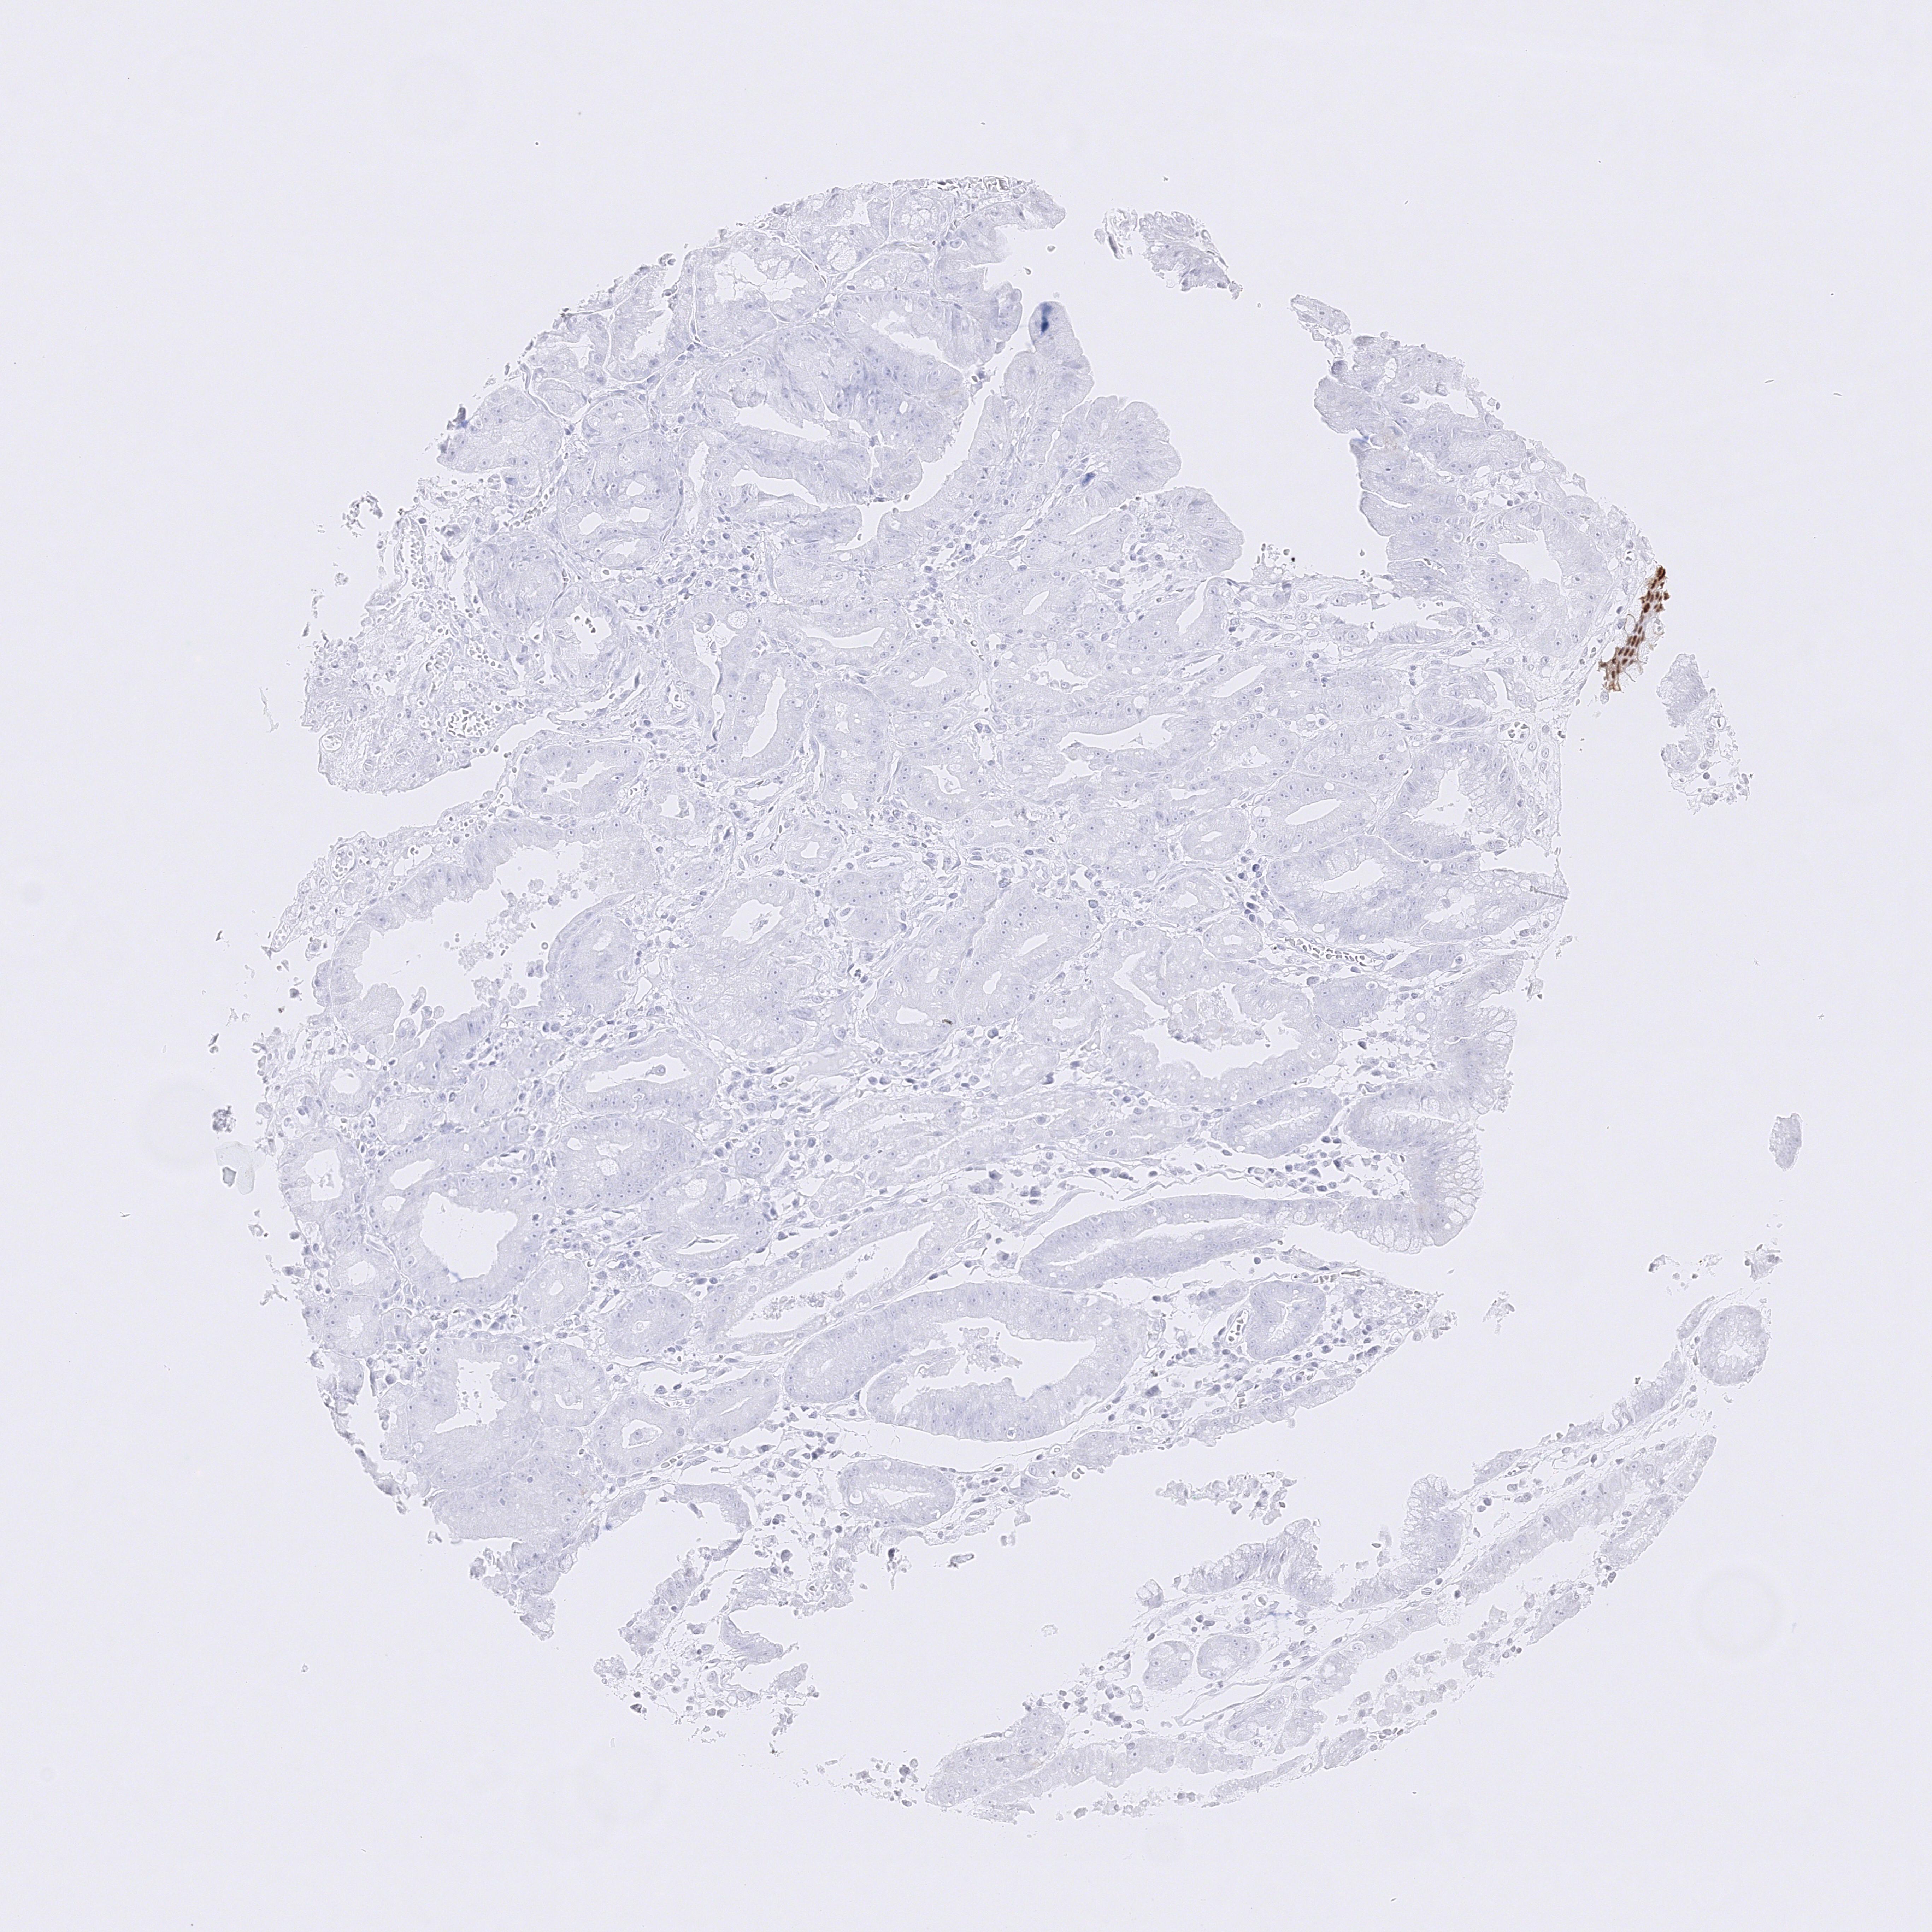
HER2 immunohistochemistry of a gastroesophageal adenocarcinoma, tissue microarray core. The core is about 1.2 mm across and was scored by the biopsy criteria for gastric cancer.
{"her2_score": "0", "interpretation": "negative"}